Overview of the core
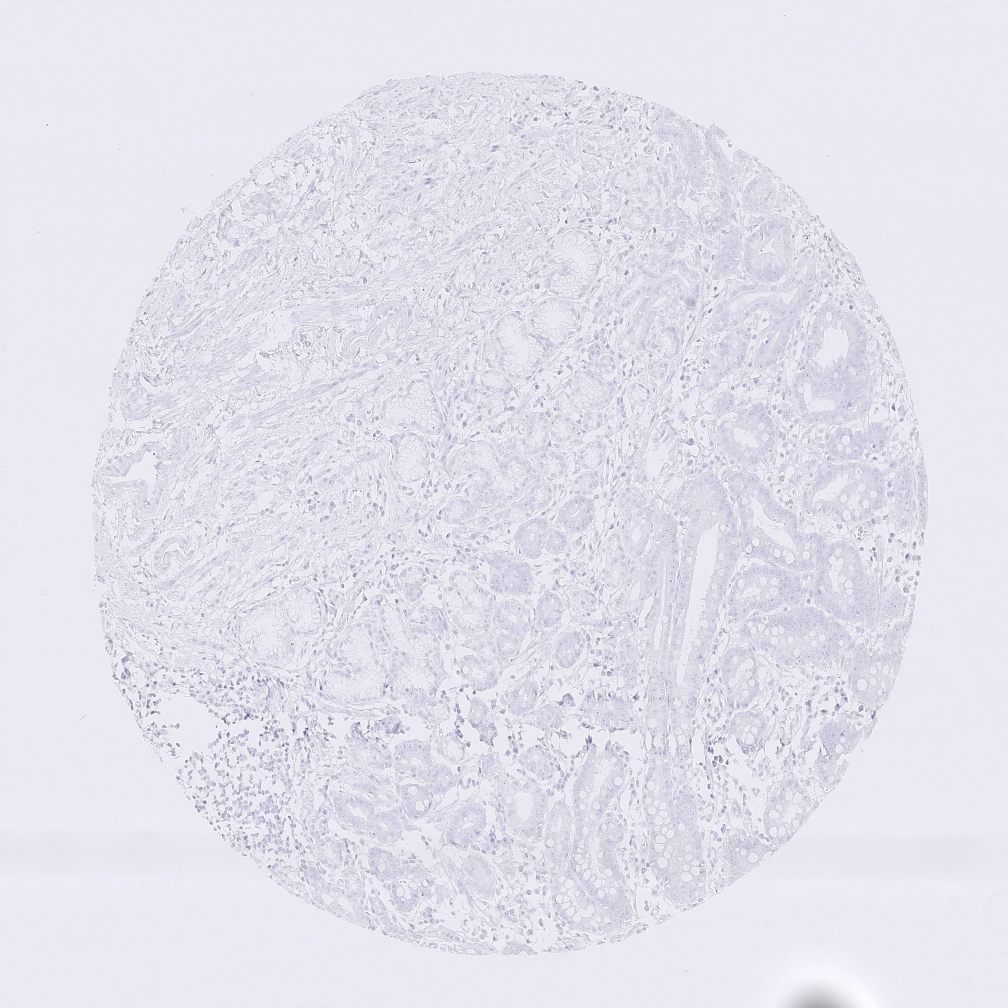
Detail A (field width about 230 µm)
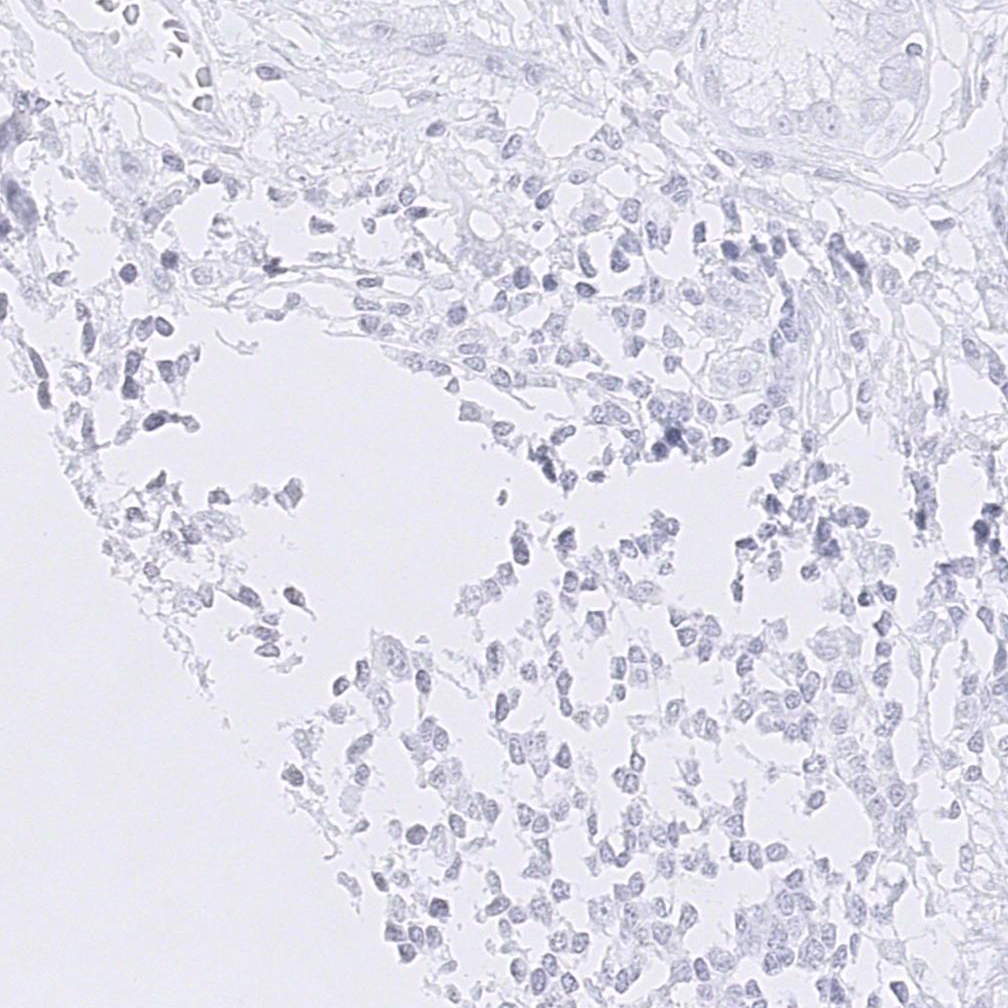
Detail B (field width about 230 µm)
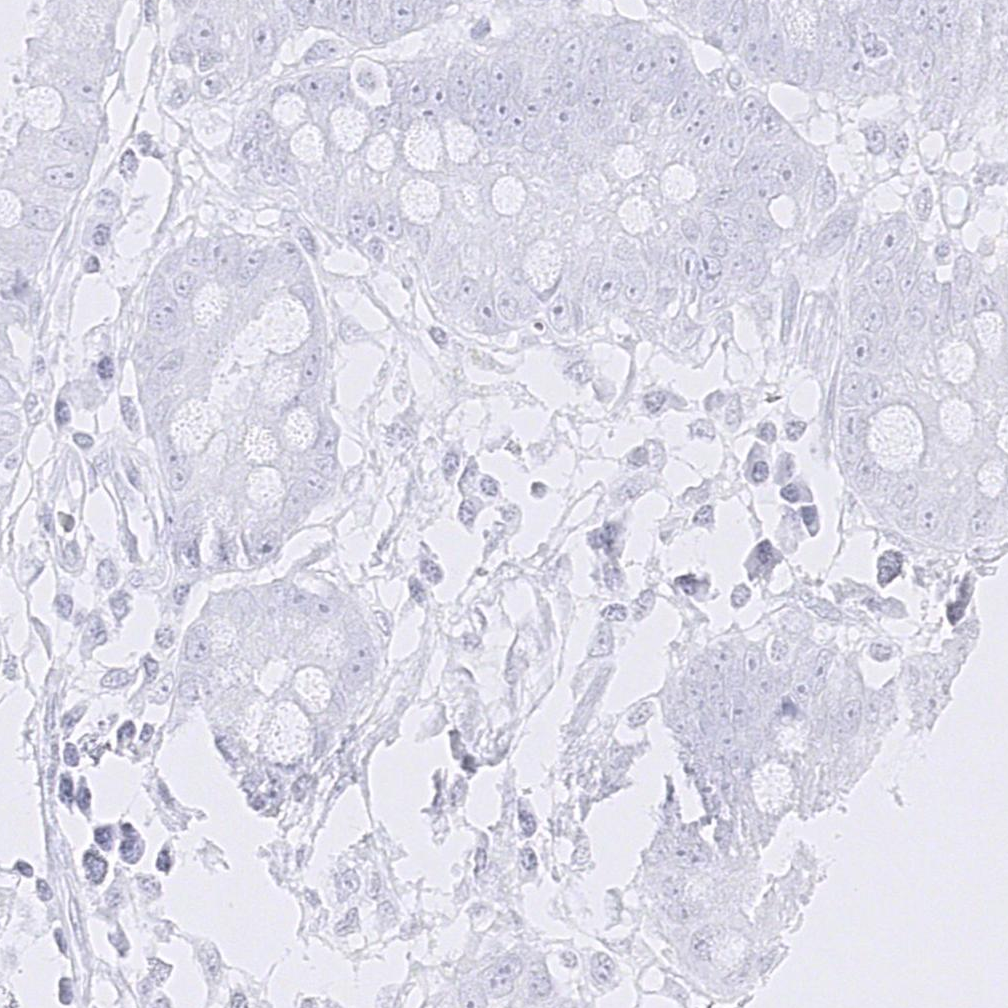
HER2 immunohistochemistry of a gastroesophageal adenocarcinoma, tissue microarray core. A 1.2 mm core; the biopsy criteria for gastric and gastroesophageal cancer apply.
{"her2_ihc_score": "0", "interpretation": "negative"}